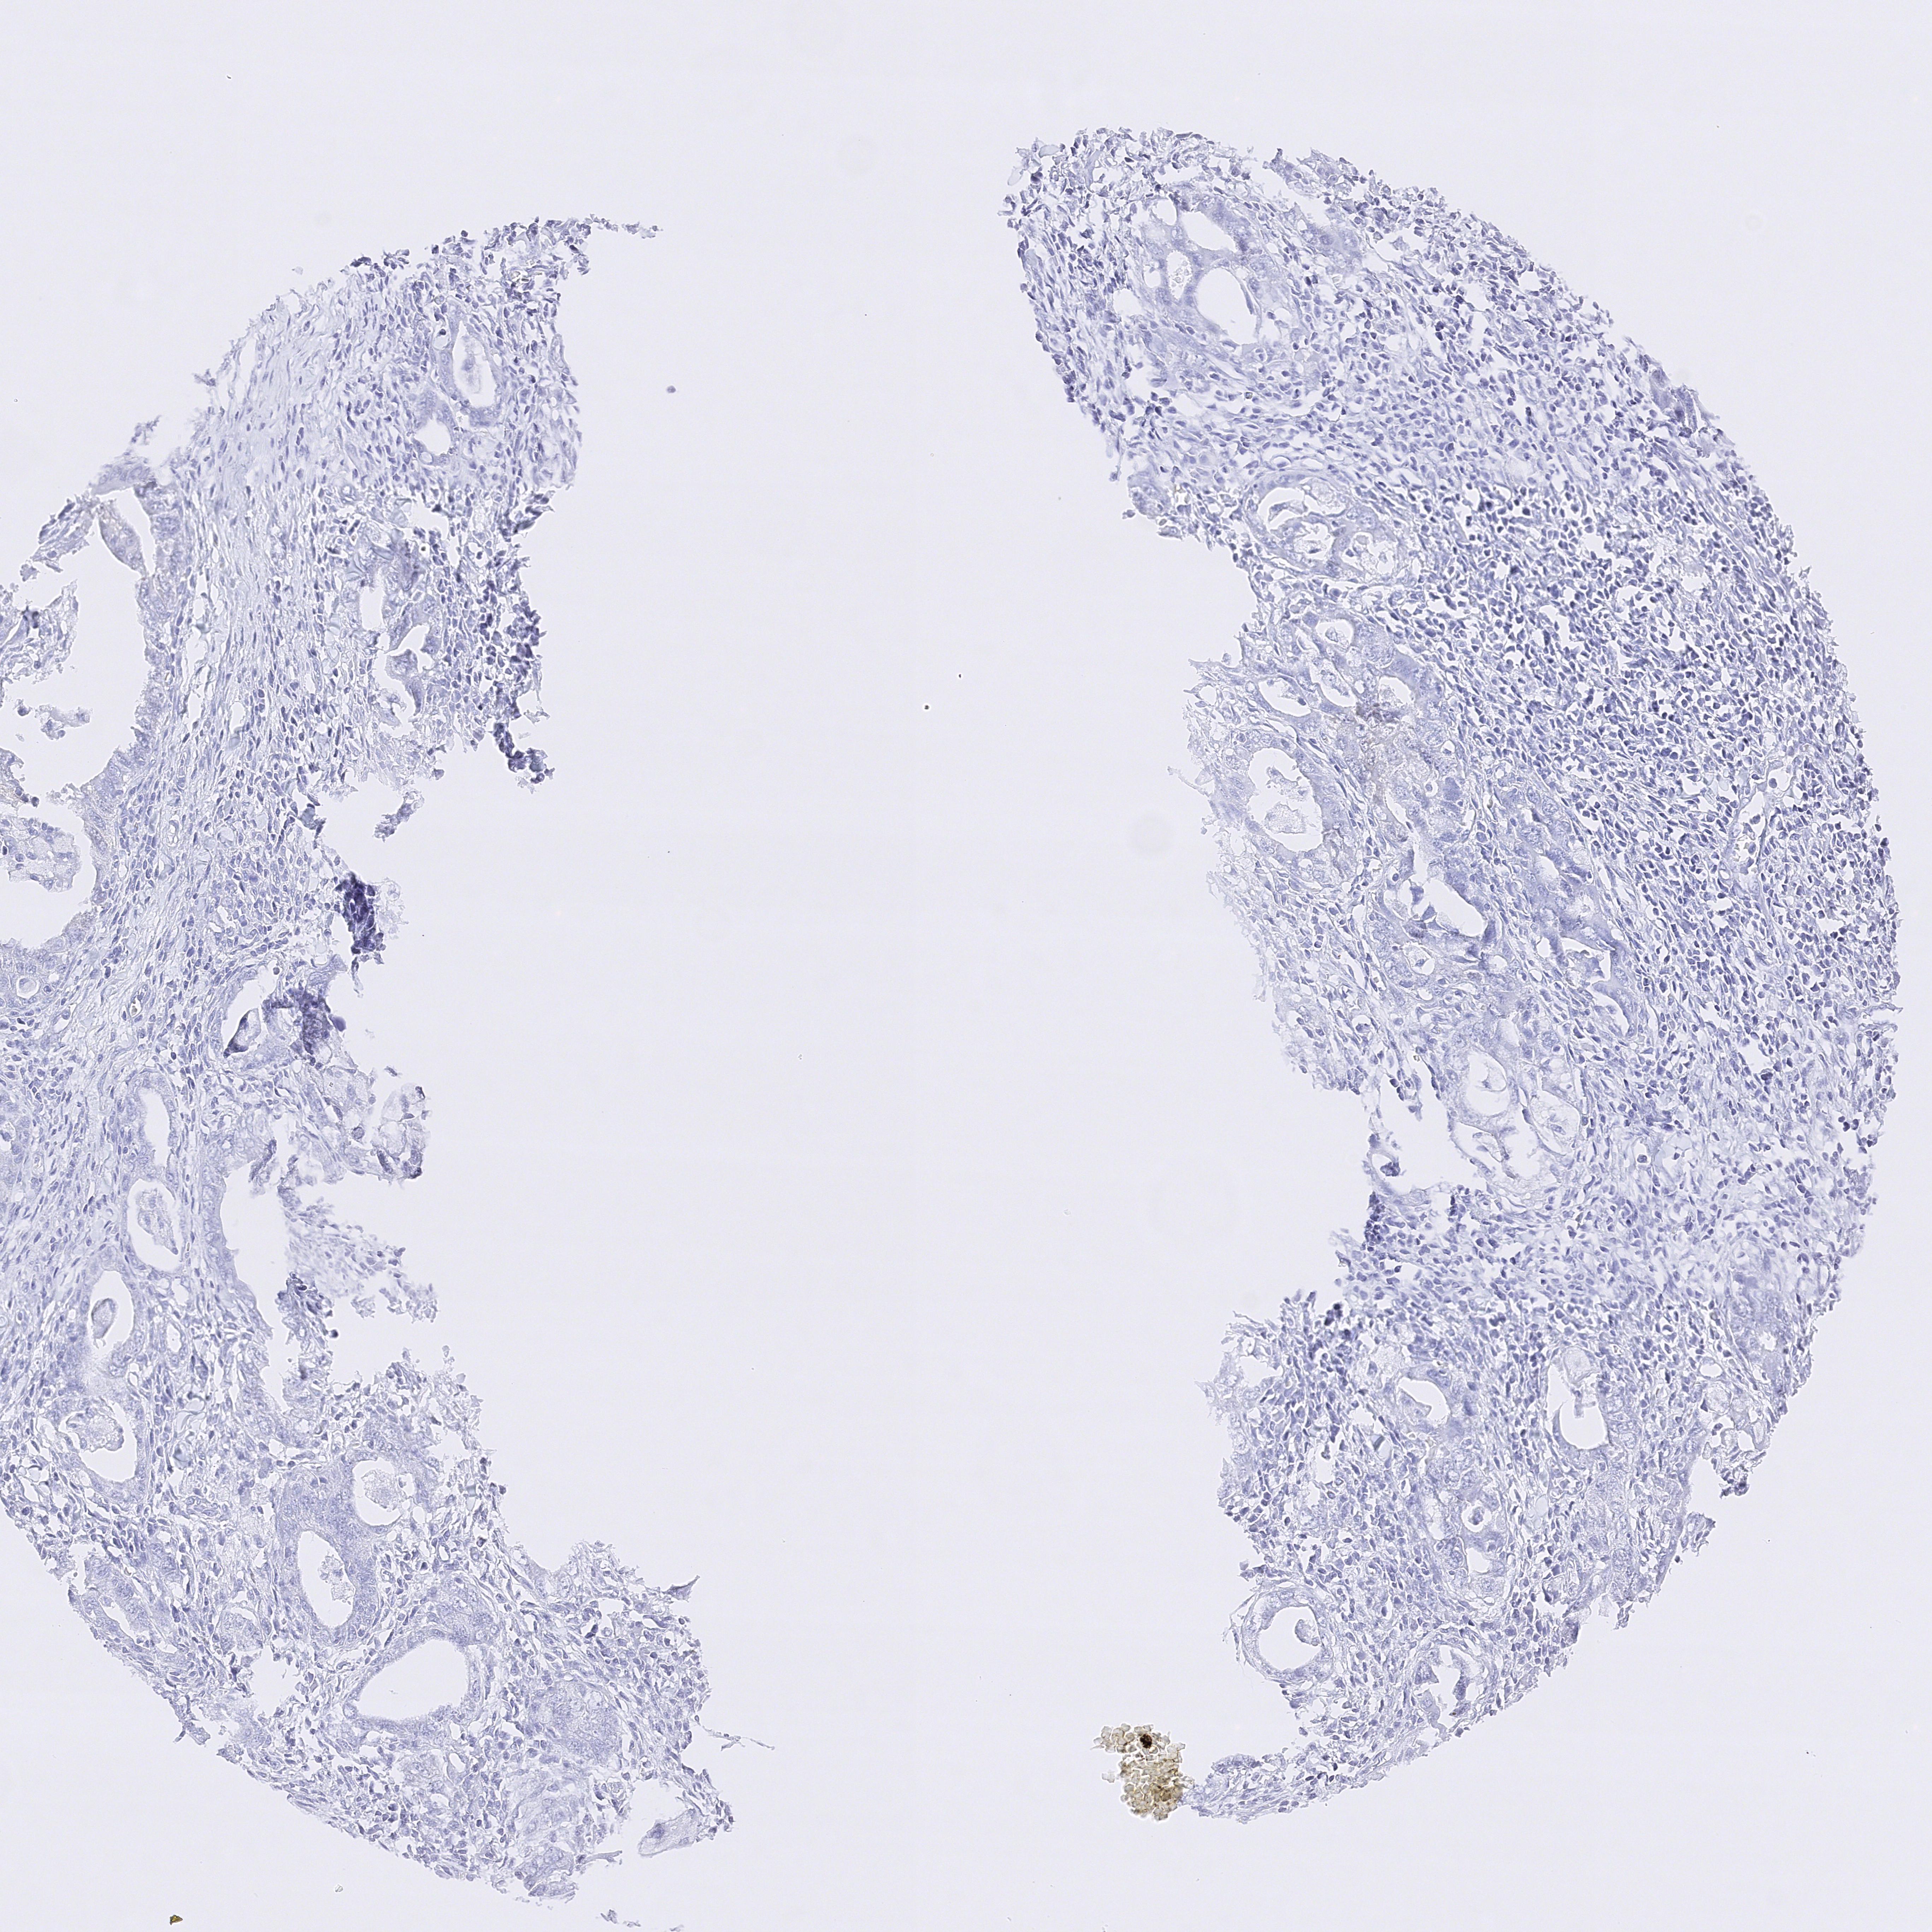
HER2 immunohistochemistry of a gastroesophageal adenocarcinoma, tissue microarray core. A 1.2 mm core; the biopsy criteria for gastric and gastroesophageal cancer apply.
HER2 IHC score 0, negative.